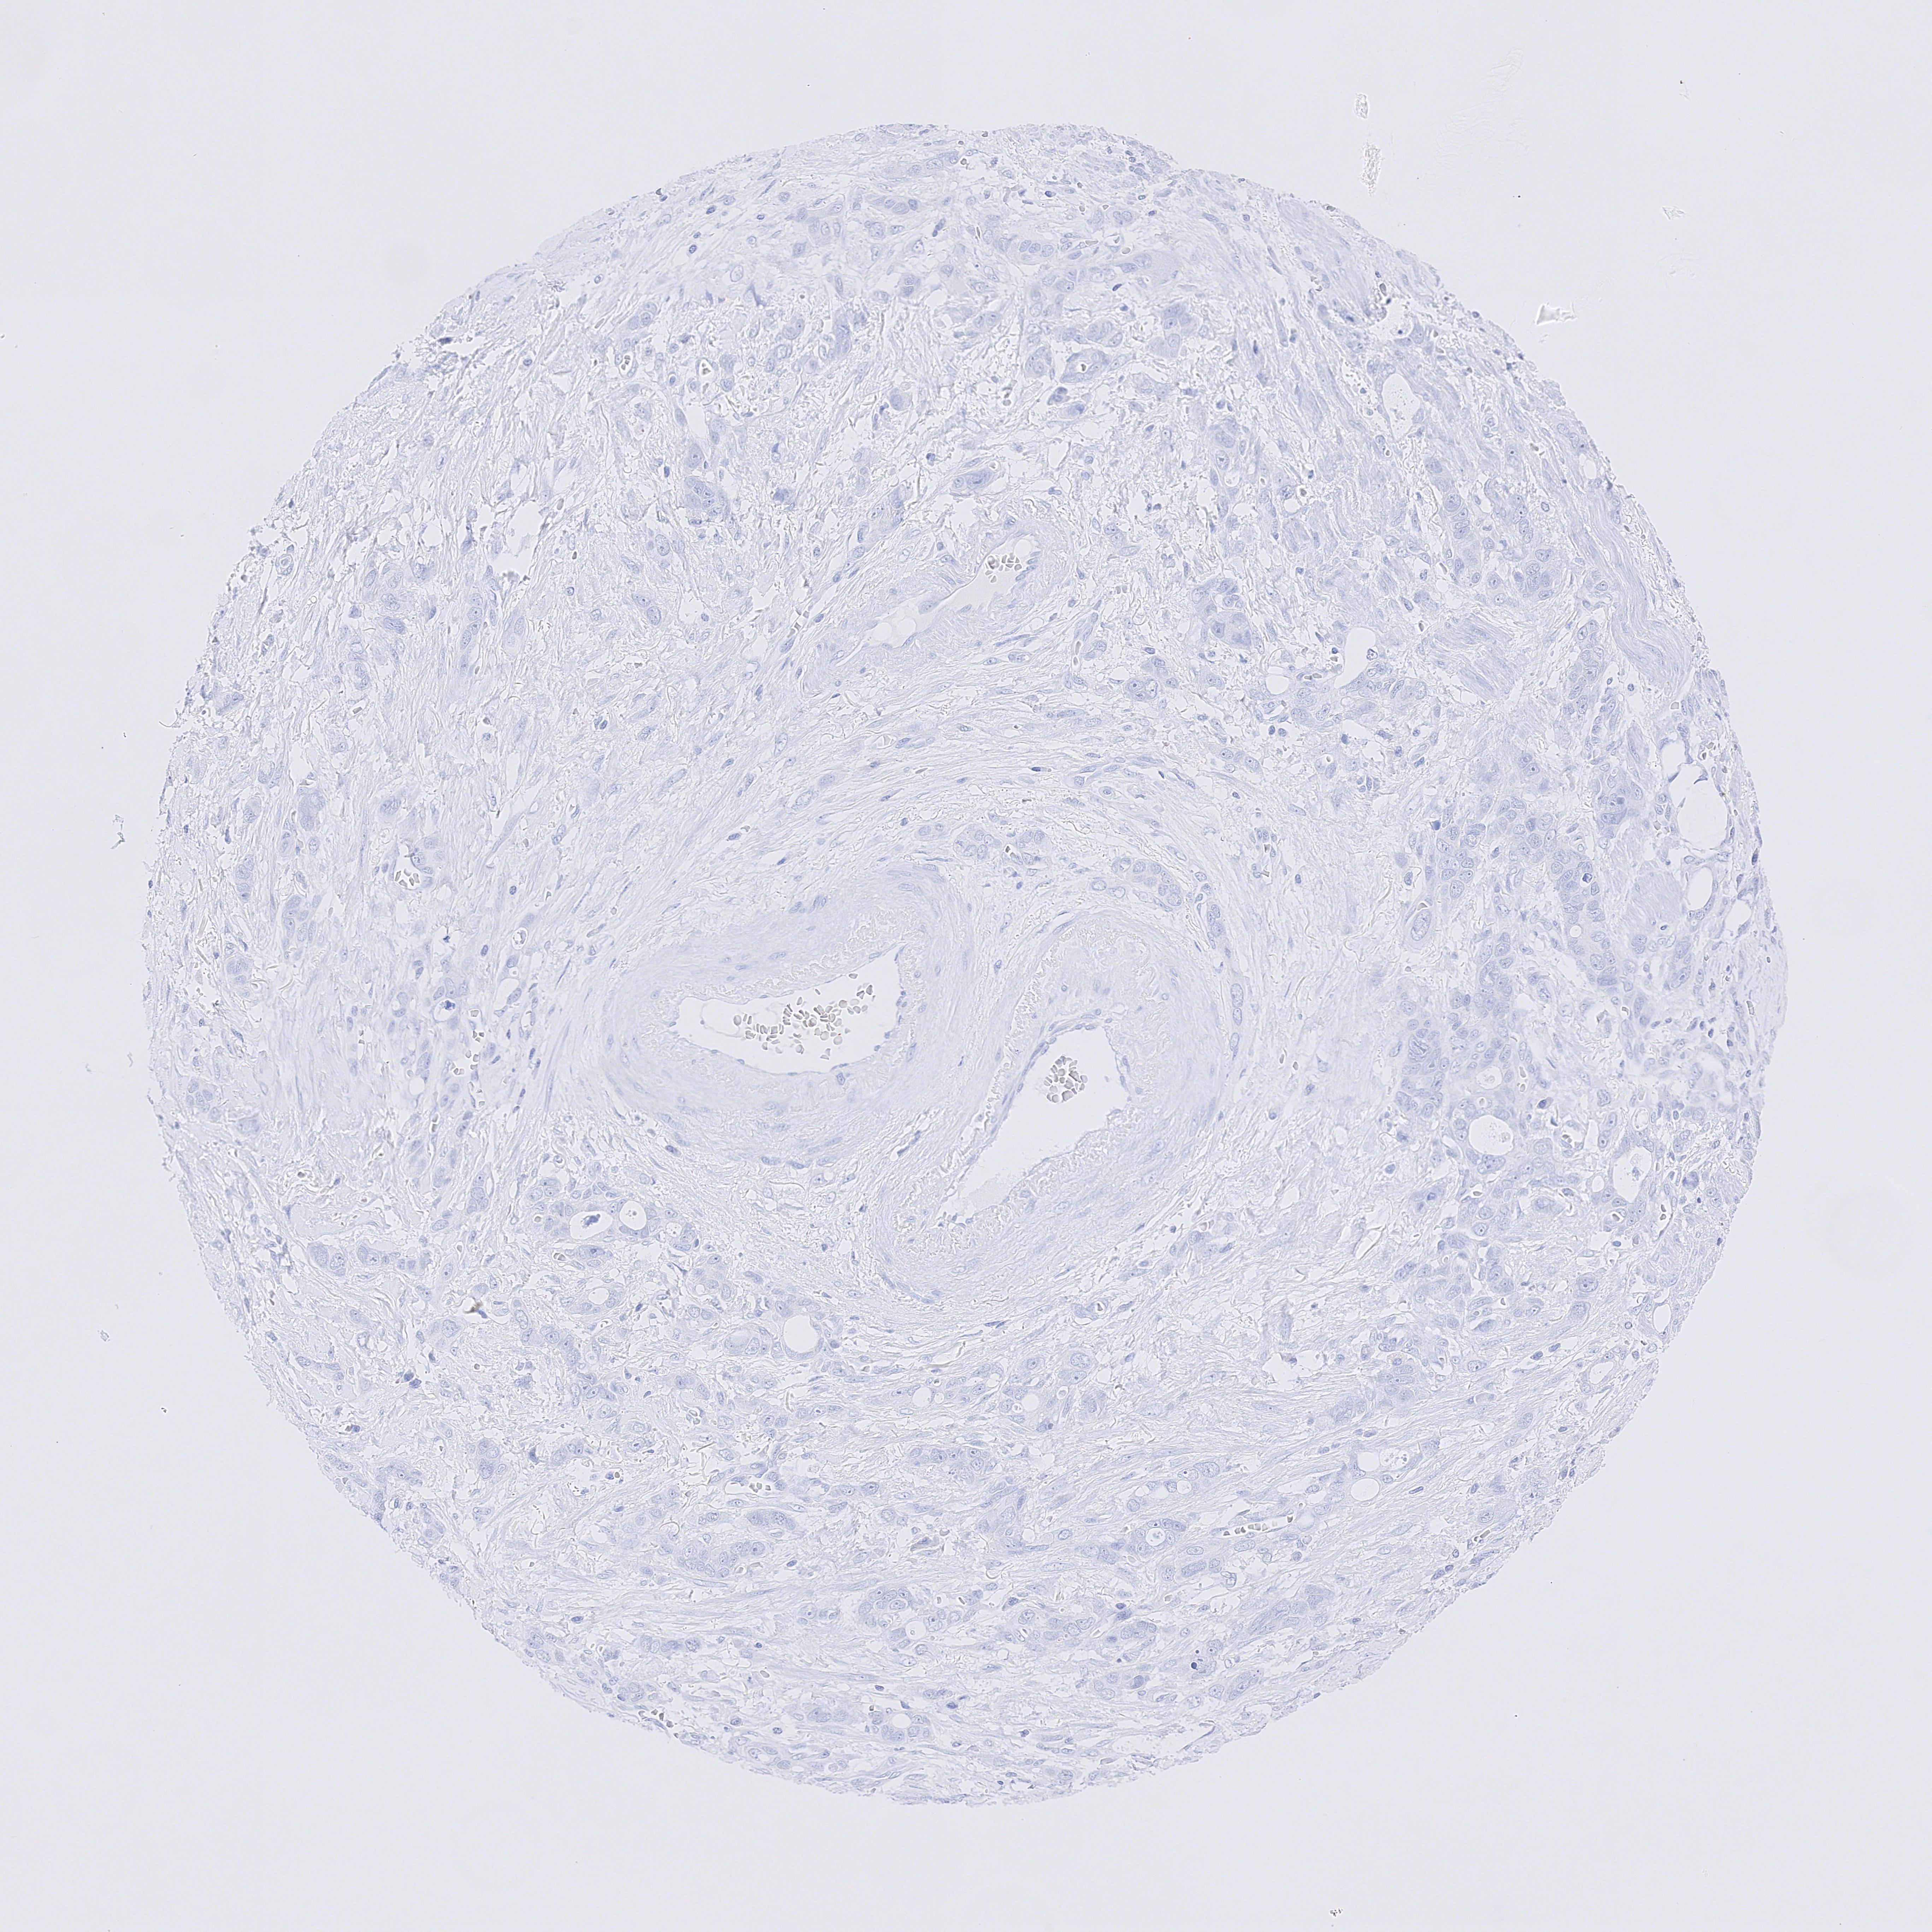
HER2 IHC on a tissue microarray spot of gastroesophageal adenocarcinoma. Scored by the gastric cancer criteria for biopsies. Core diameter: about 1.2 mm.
HER2 score: 0 (negative).